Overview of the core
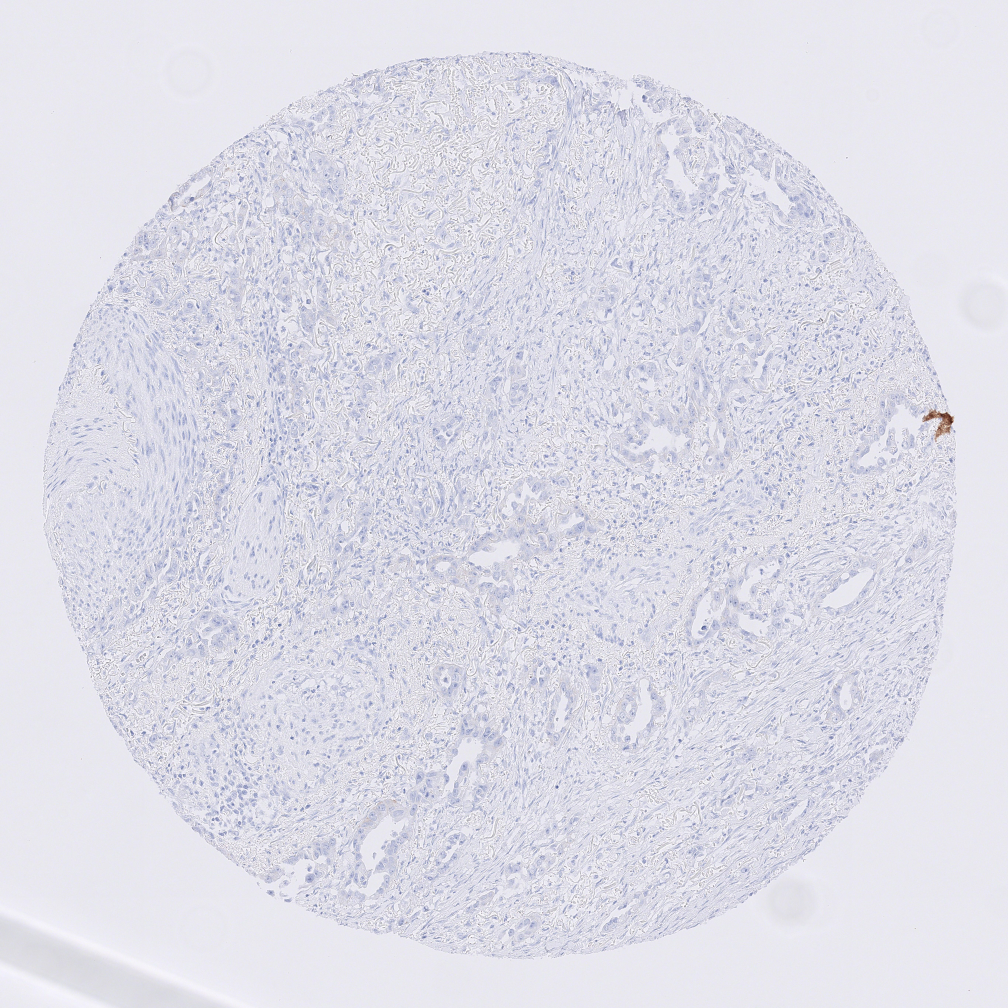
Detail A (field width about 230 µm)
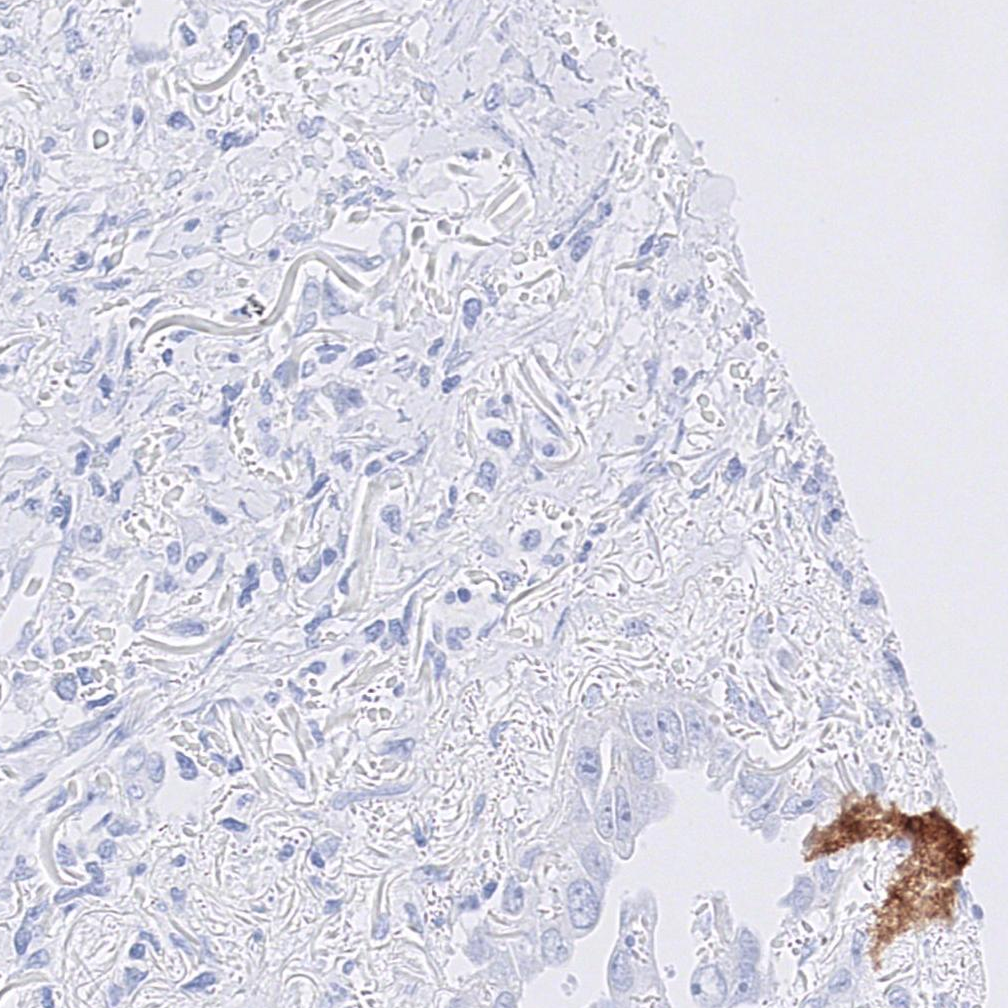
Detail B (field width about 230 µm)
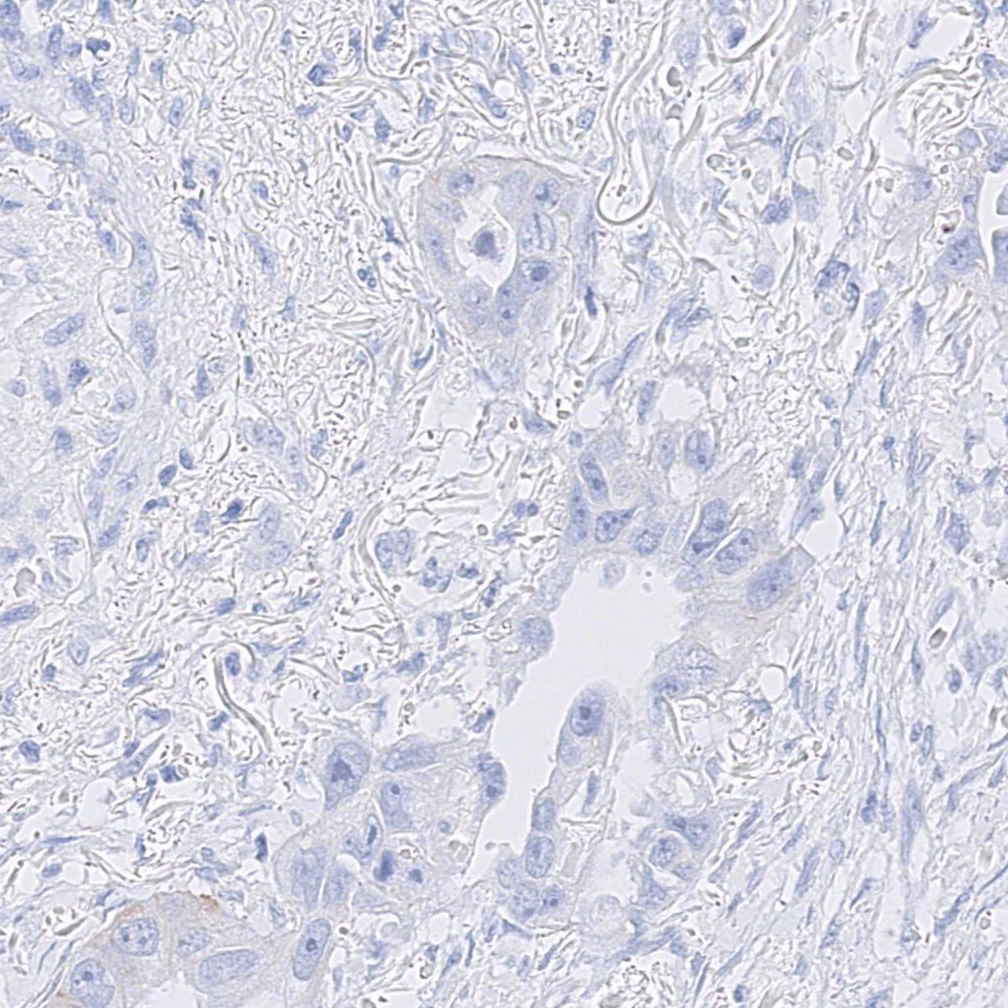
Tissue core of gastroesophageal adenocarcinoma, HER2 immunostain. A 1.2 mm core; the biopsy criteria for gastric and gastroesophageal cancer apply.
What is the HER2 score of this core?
Score 0, which is negative.